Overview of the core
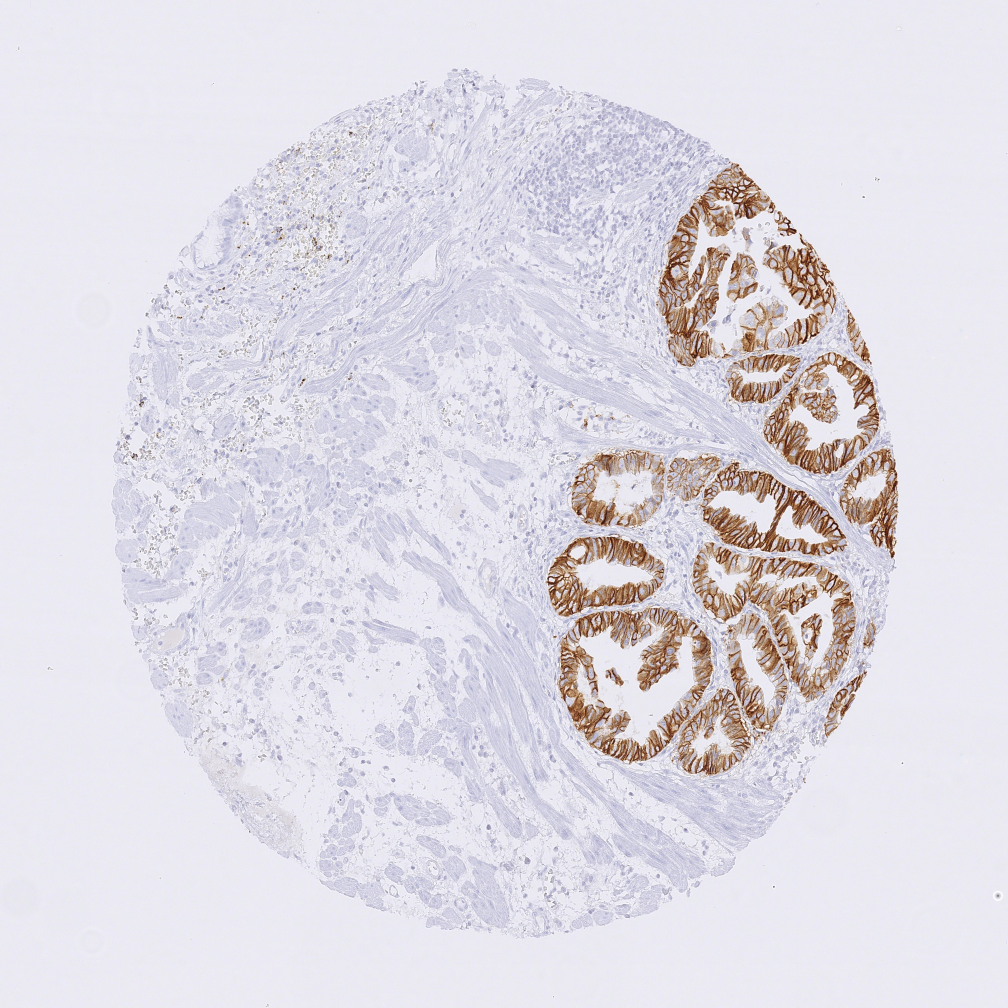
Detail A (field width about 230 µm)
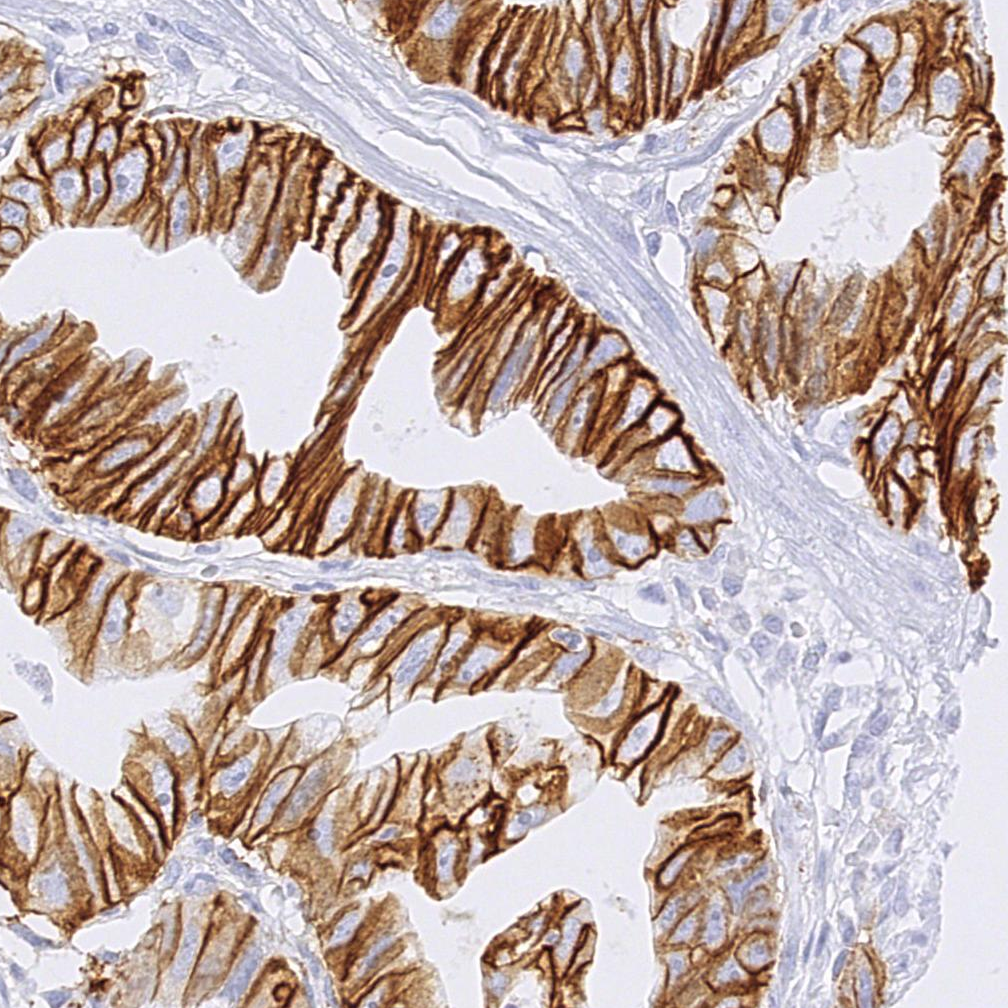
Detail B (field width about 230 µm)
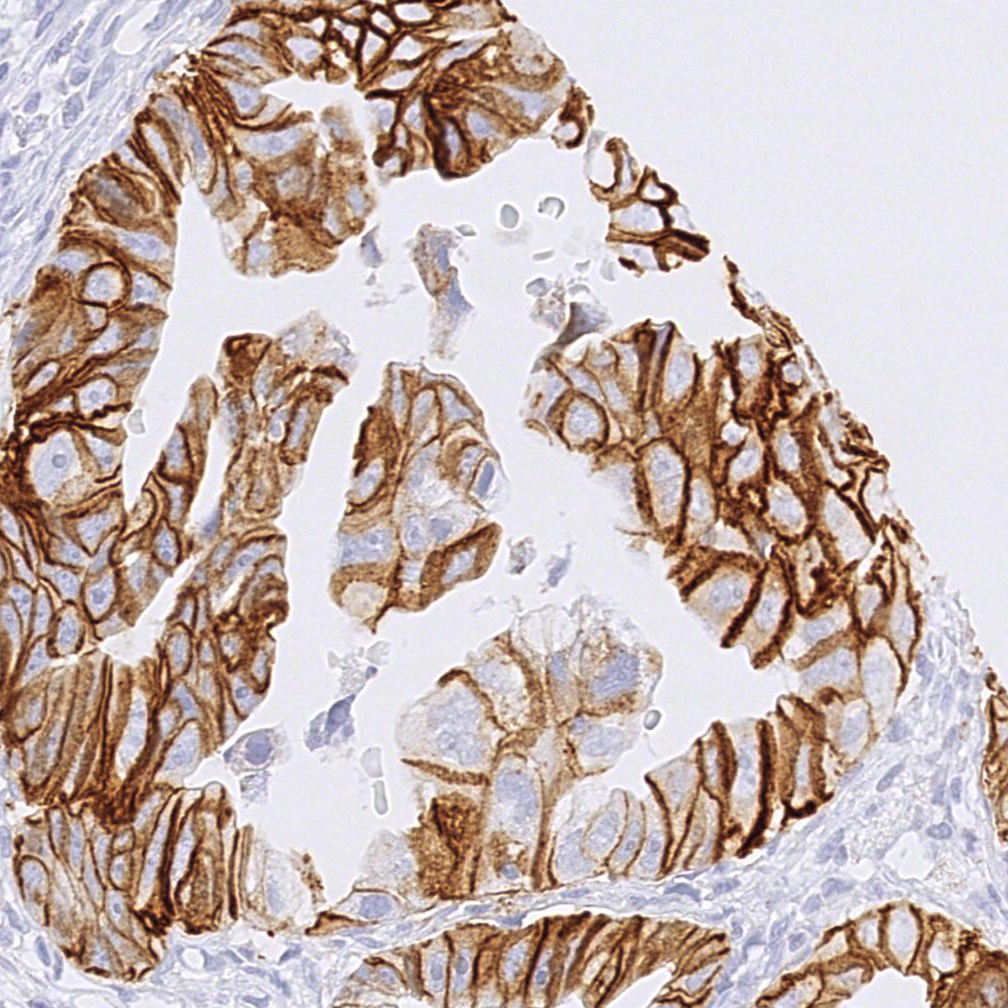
HER2 IHC on a tissue microarray spot of gastroesophageal adenocarcinoma.
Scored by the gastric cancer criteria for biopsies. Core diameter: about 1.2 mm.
IHC score: 3+ (positive).